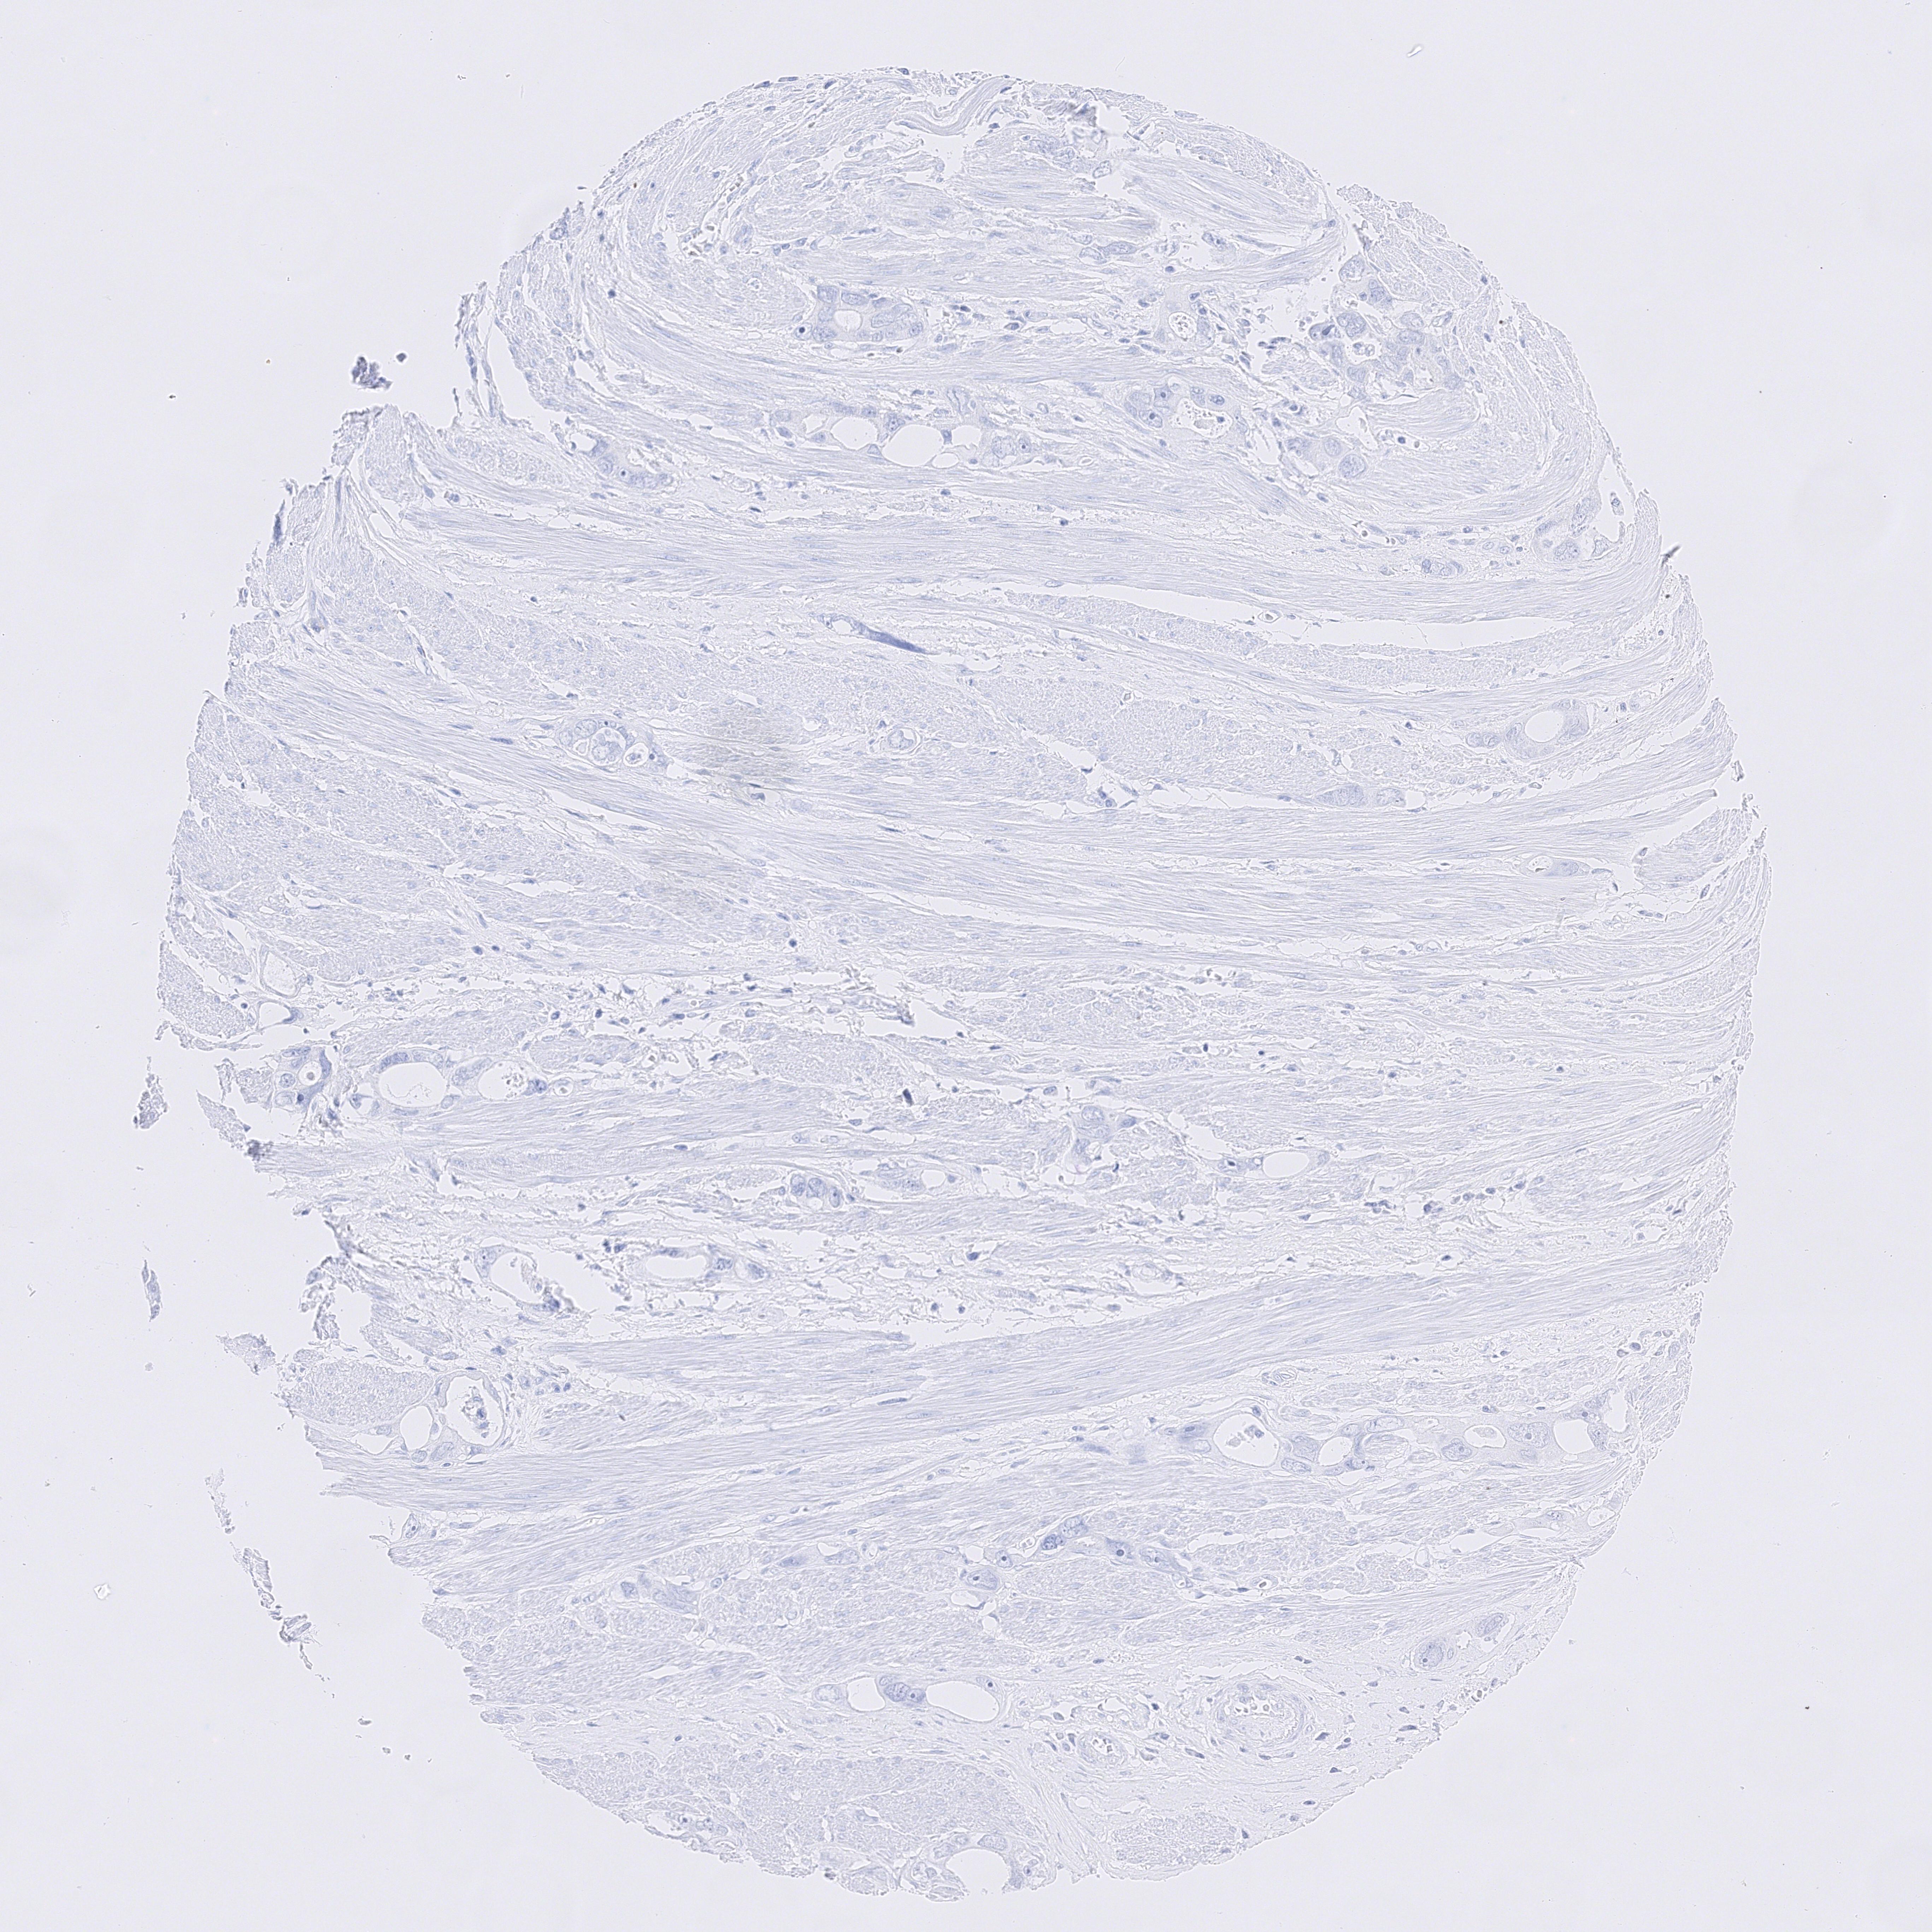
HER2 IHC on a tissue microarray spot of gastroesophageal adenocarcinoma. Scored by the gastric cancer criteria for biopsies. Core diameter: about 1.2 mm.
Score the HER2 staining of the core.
HER2 score 0, negative.